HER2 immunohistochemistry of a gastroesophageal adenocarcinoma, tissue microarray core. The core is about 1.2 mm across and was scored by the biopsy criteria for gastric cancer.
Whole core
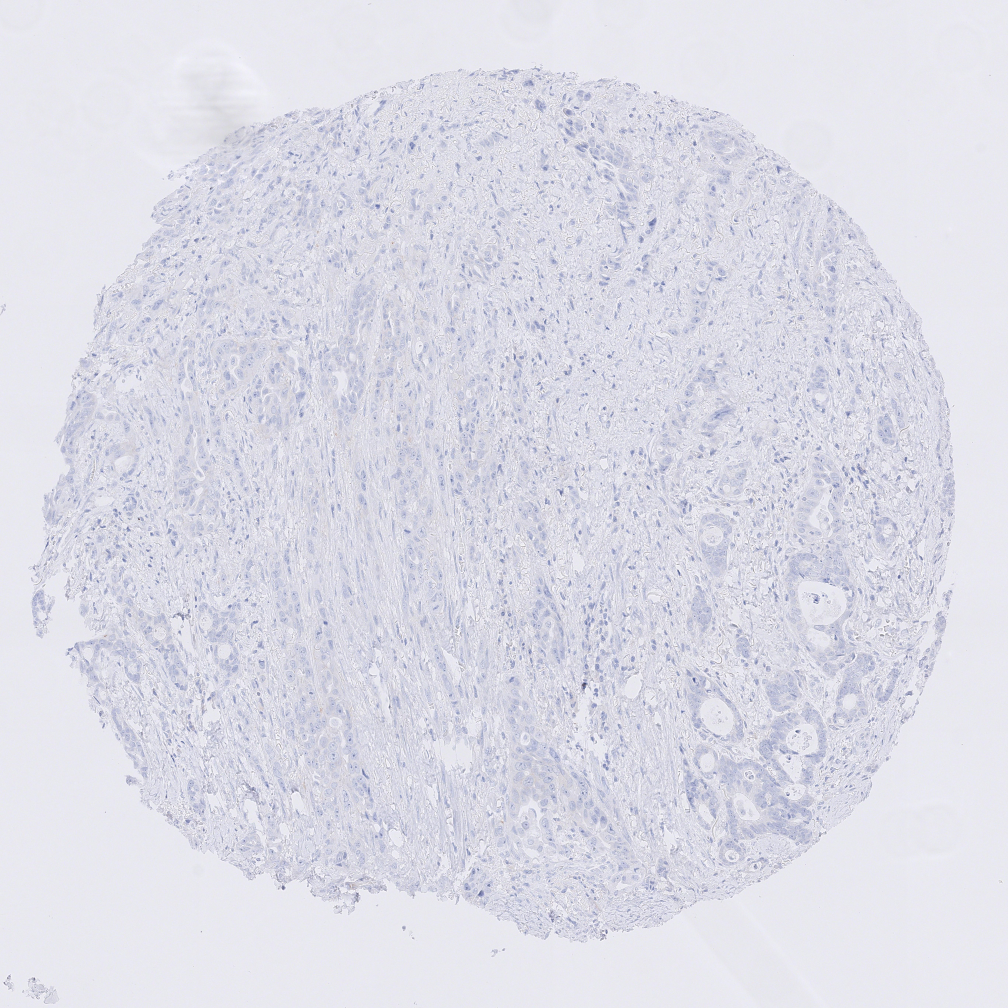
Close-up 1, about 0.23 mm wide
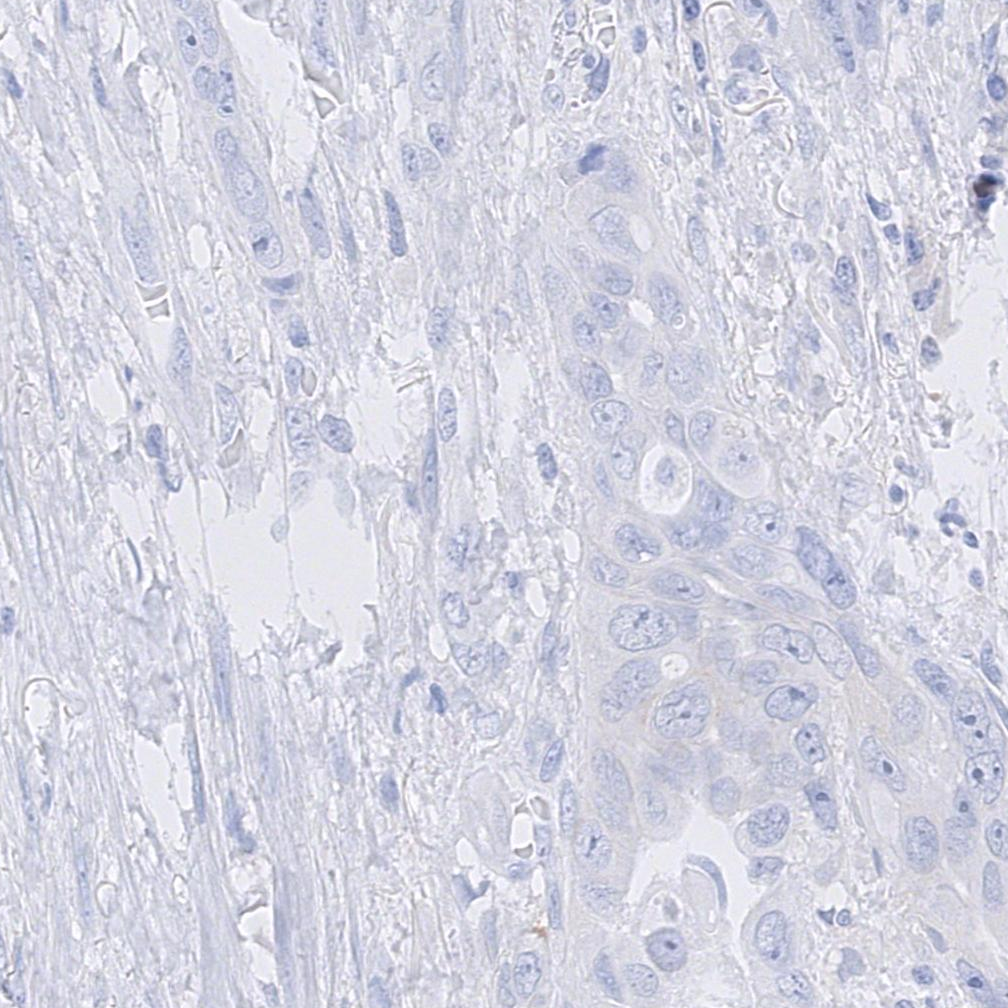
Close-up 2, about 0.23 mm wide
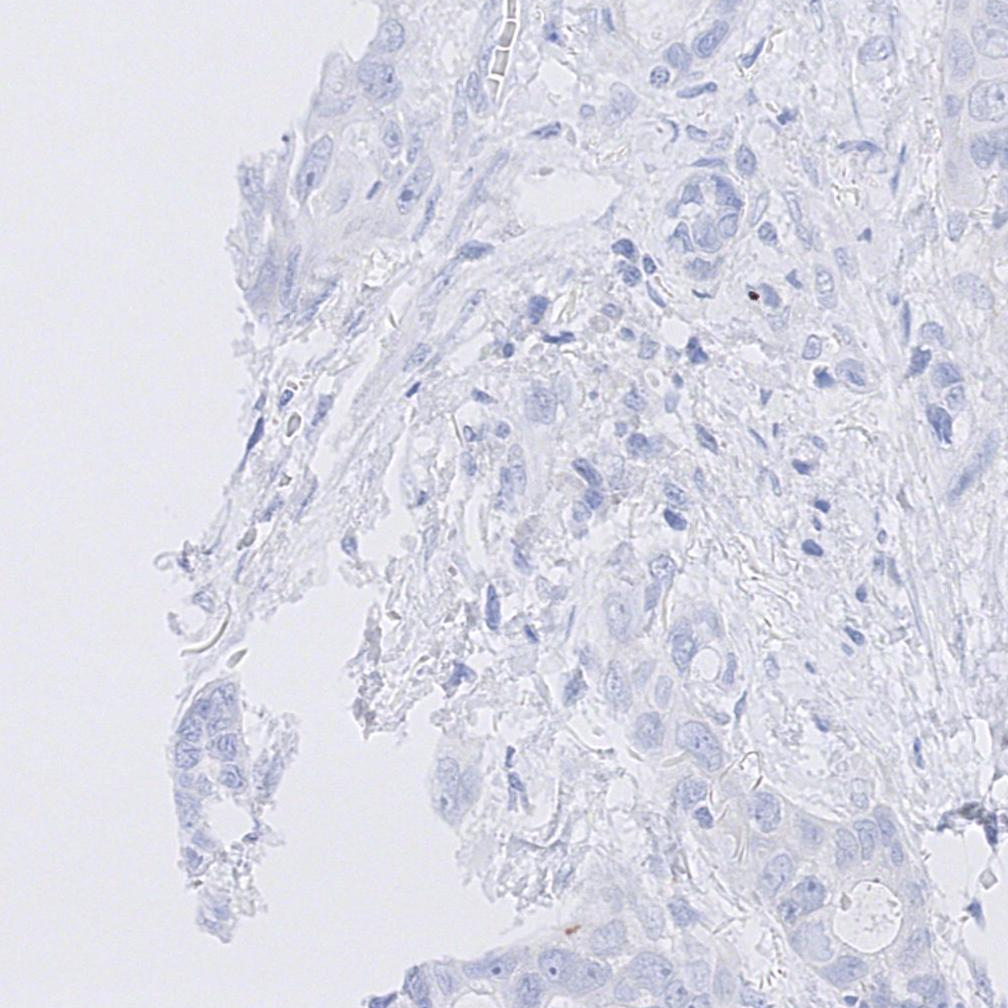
HER2 status: negative